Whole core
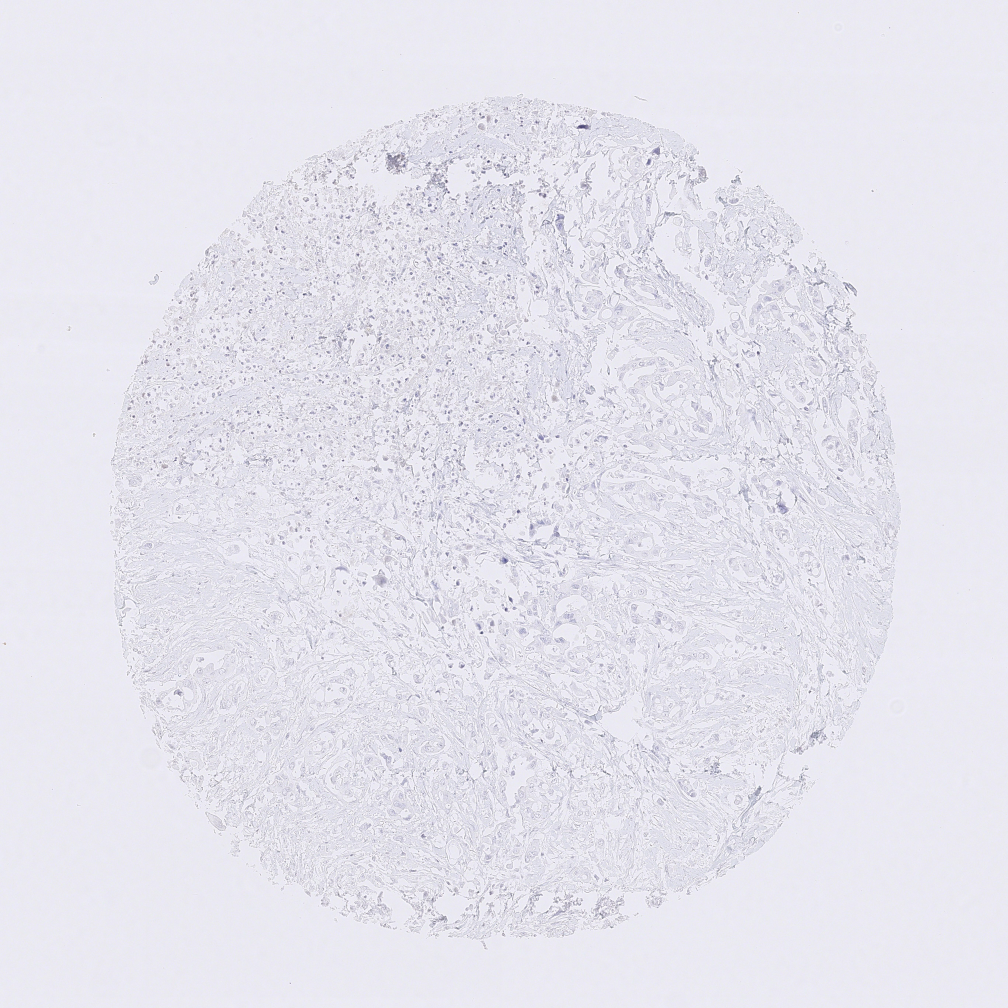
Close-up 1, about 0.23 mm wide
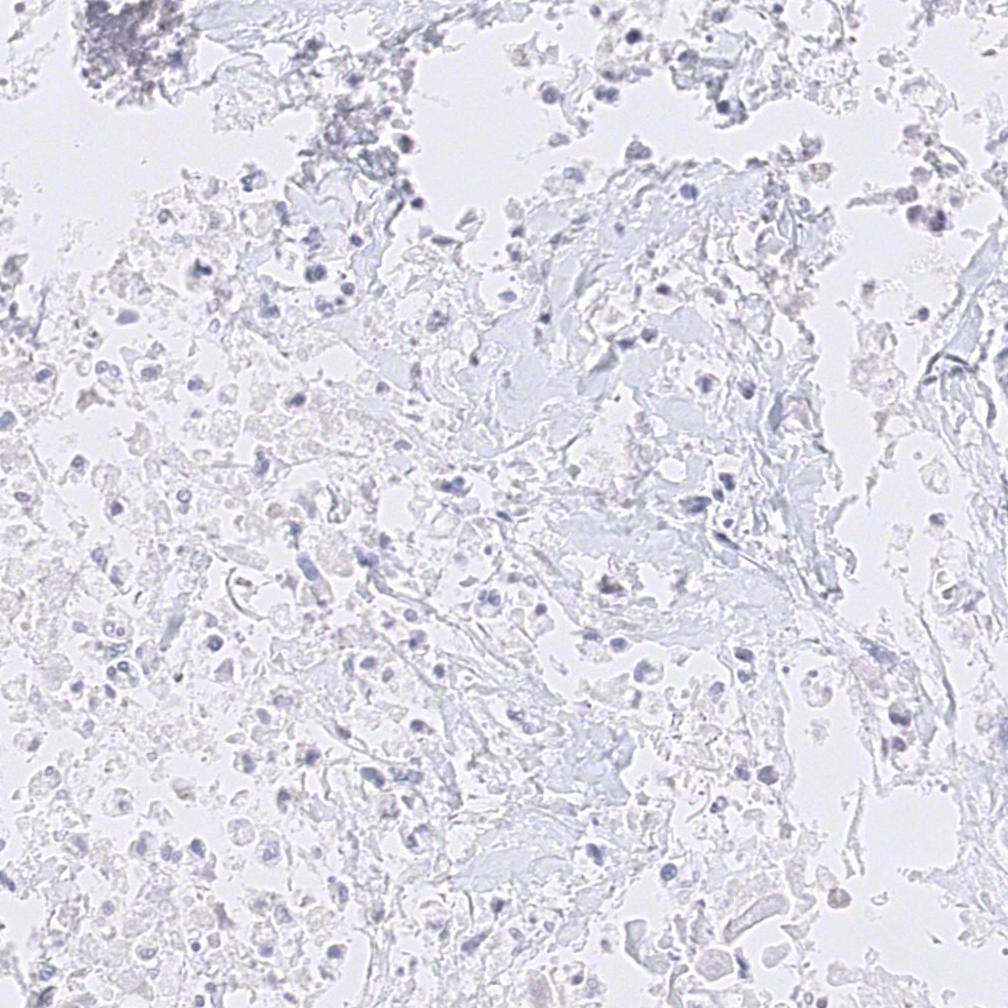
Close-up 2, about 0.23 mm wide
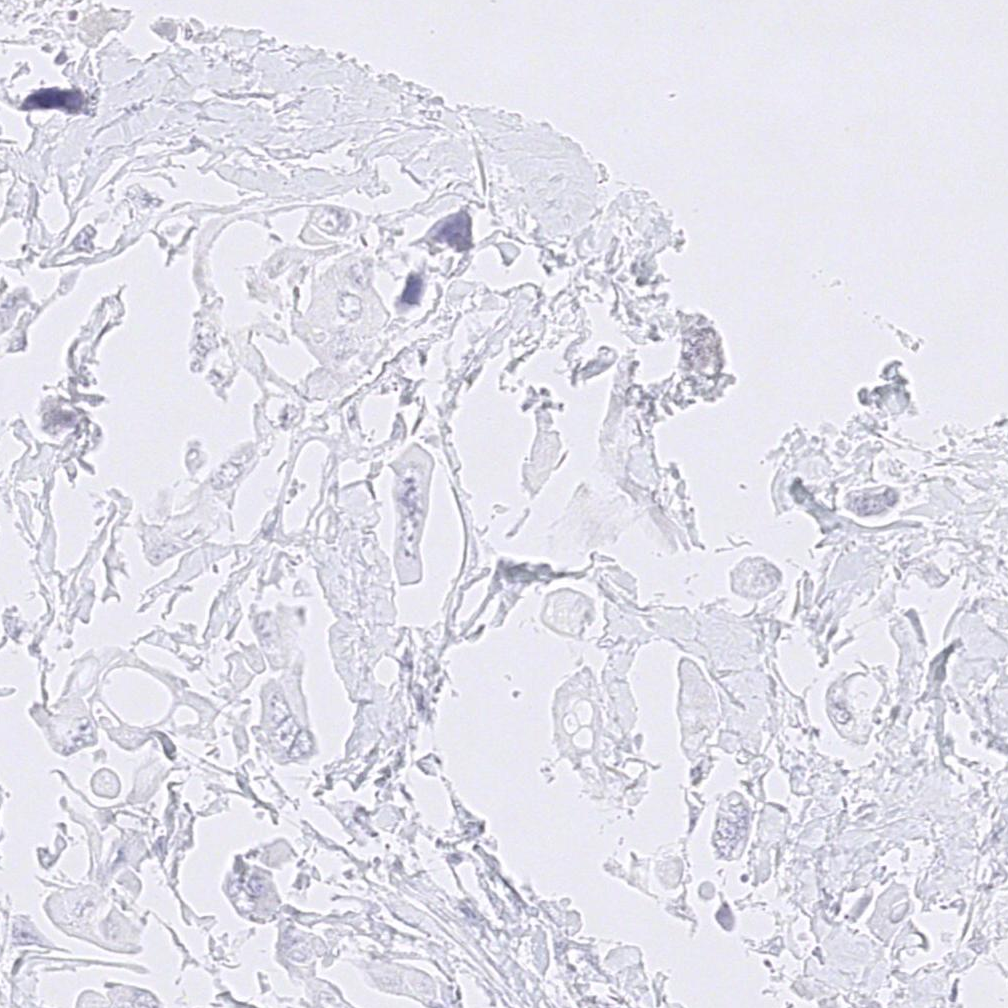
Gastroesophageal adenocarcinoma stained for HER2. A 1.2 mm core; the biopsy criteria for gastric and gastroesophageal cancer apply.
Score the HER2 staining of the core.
HER2 IHC score 0, defined as no group of 5 or more tumor cells with membrane staining. The result is negative.